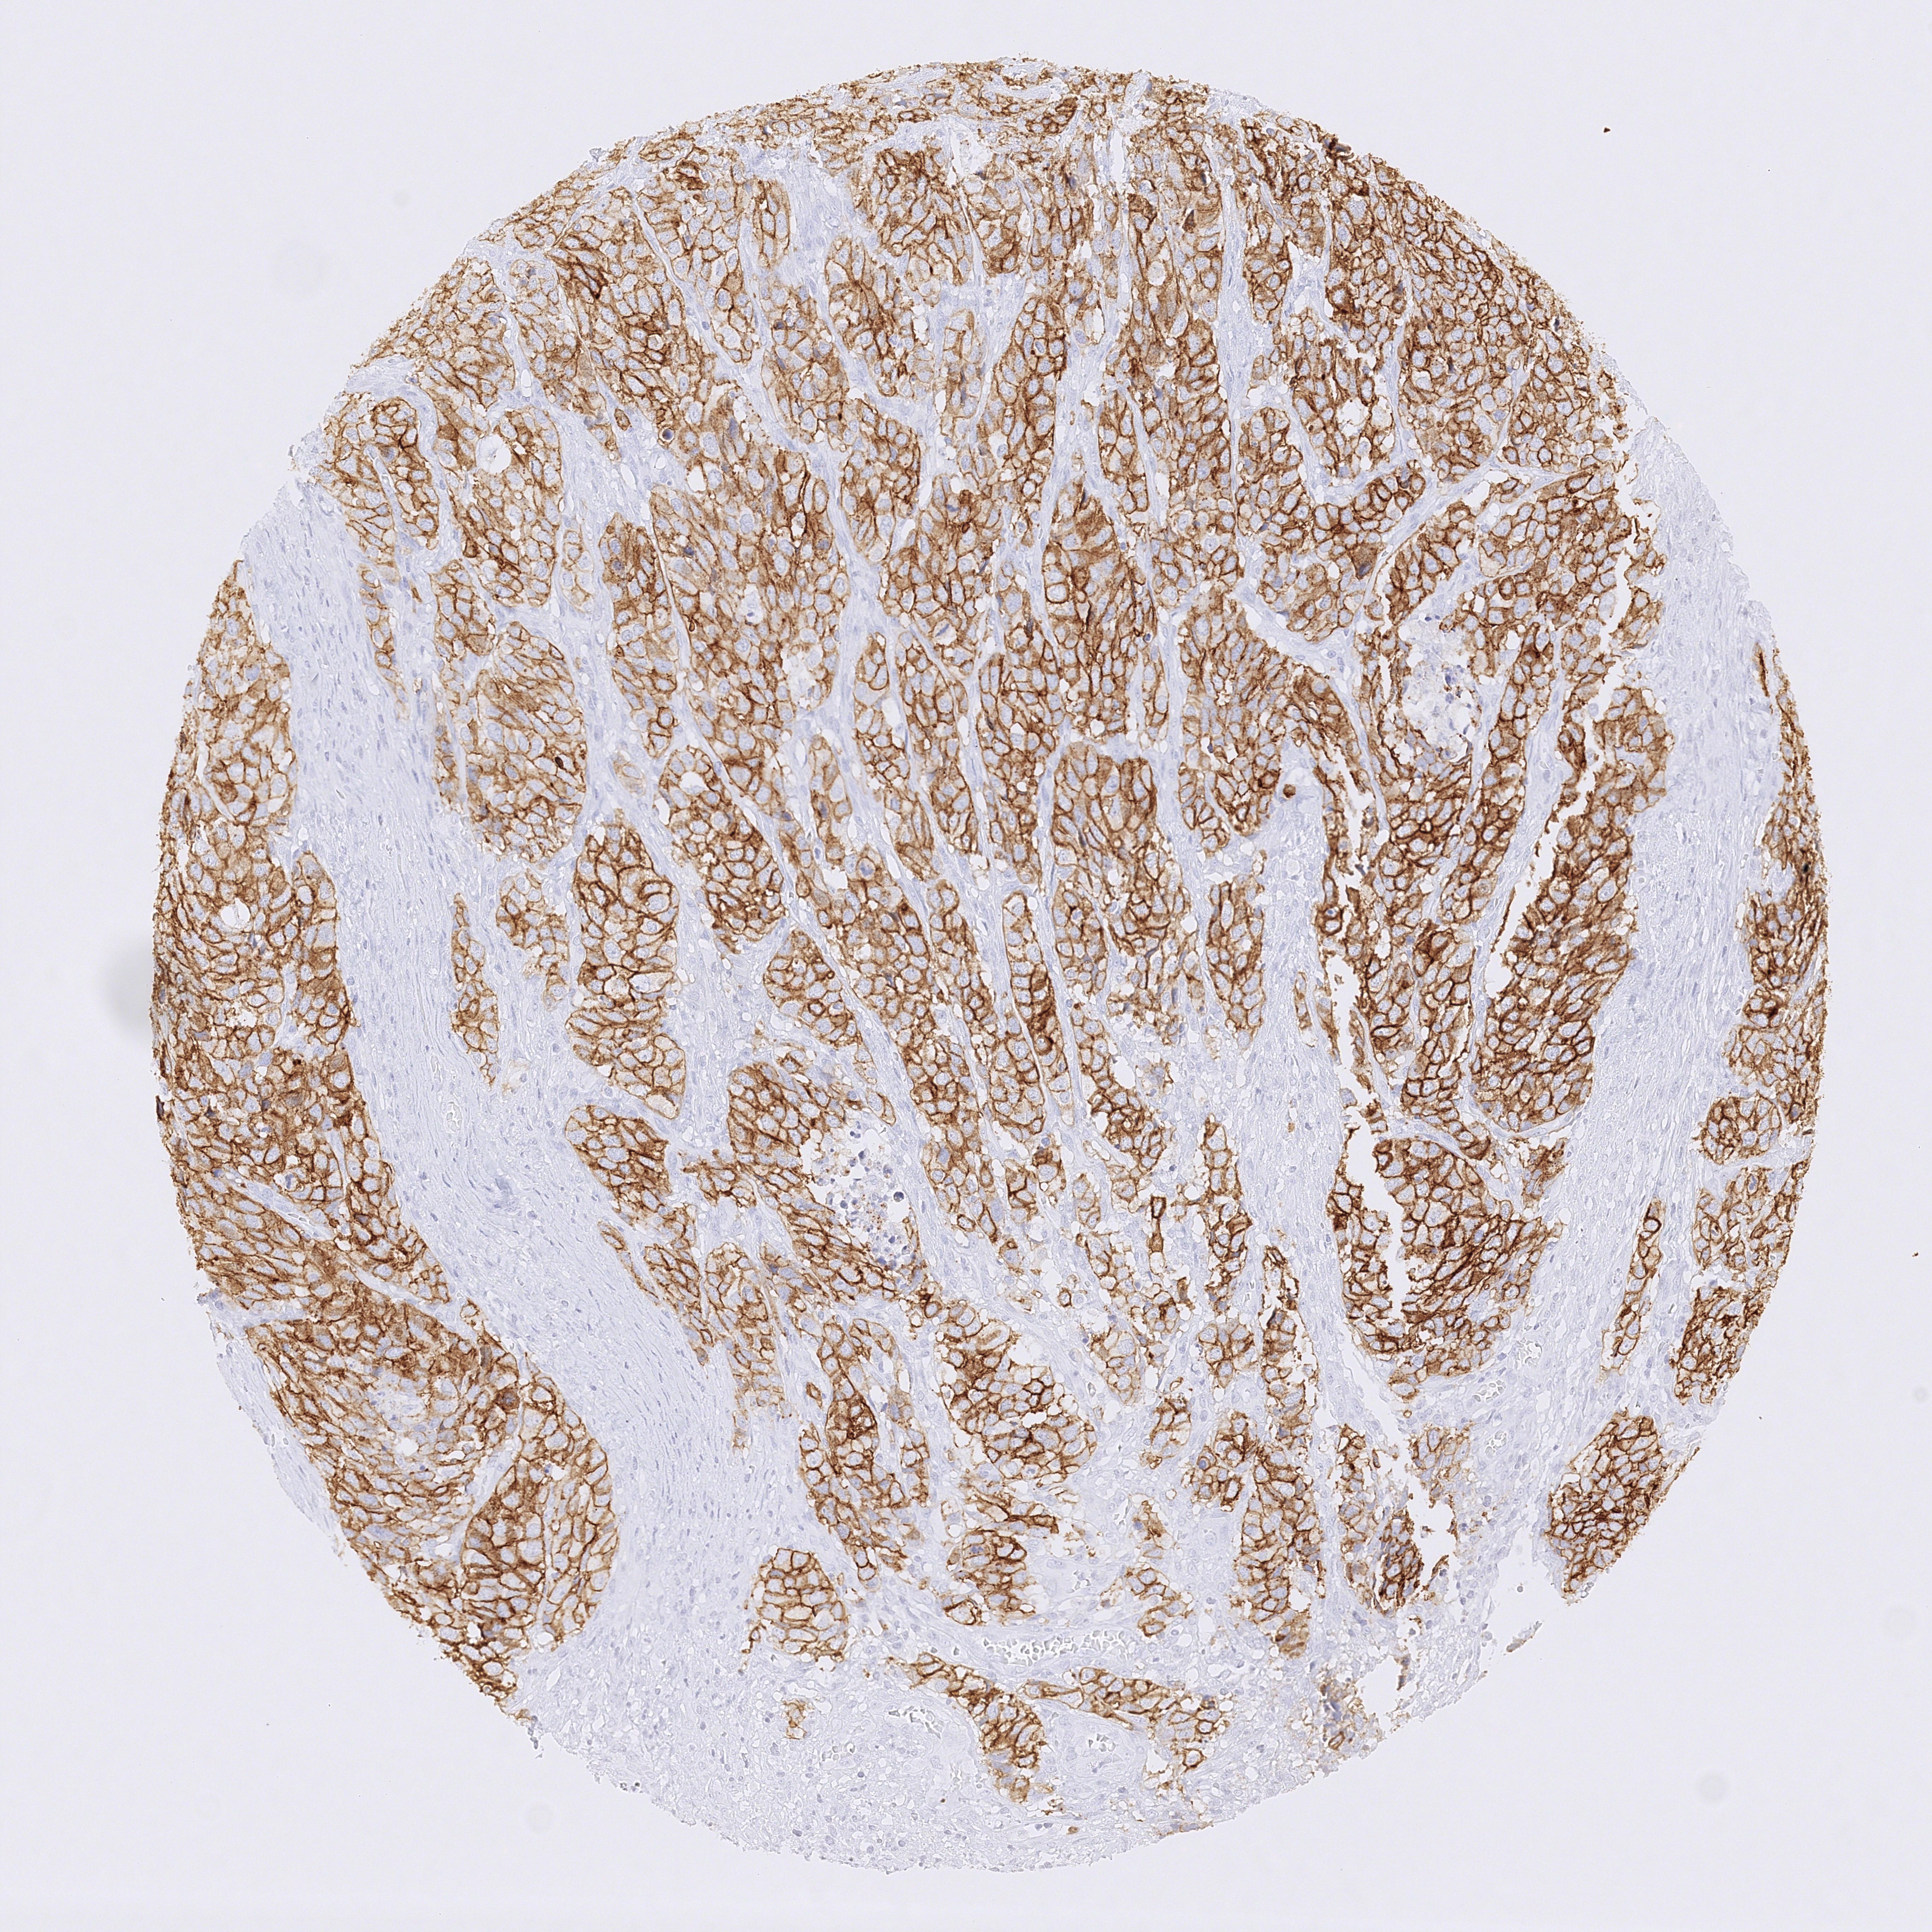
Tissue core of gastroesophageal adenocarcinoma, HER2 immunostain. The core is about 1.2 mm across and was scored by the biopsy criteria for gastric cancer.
HER2 IHC score: 3+, positive. This score means a cluster of 5 or more tumor cells with strong membrane staining, complete, basolateral or lateral.